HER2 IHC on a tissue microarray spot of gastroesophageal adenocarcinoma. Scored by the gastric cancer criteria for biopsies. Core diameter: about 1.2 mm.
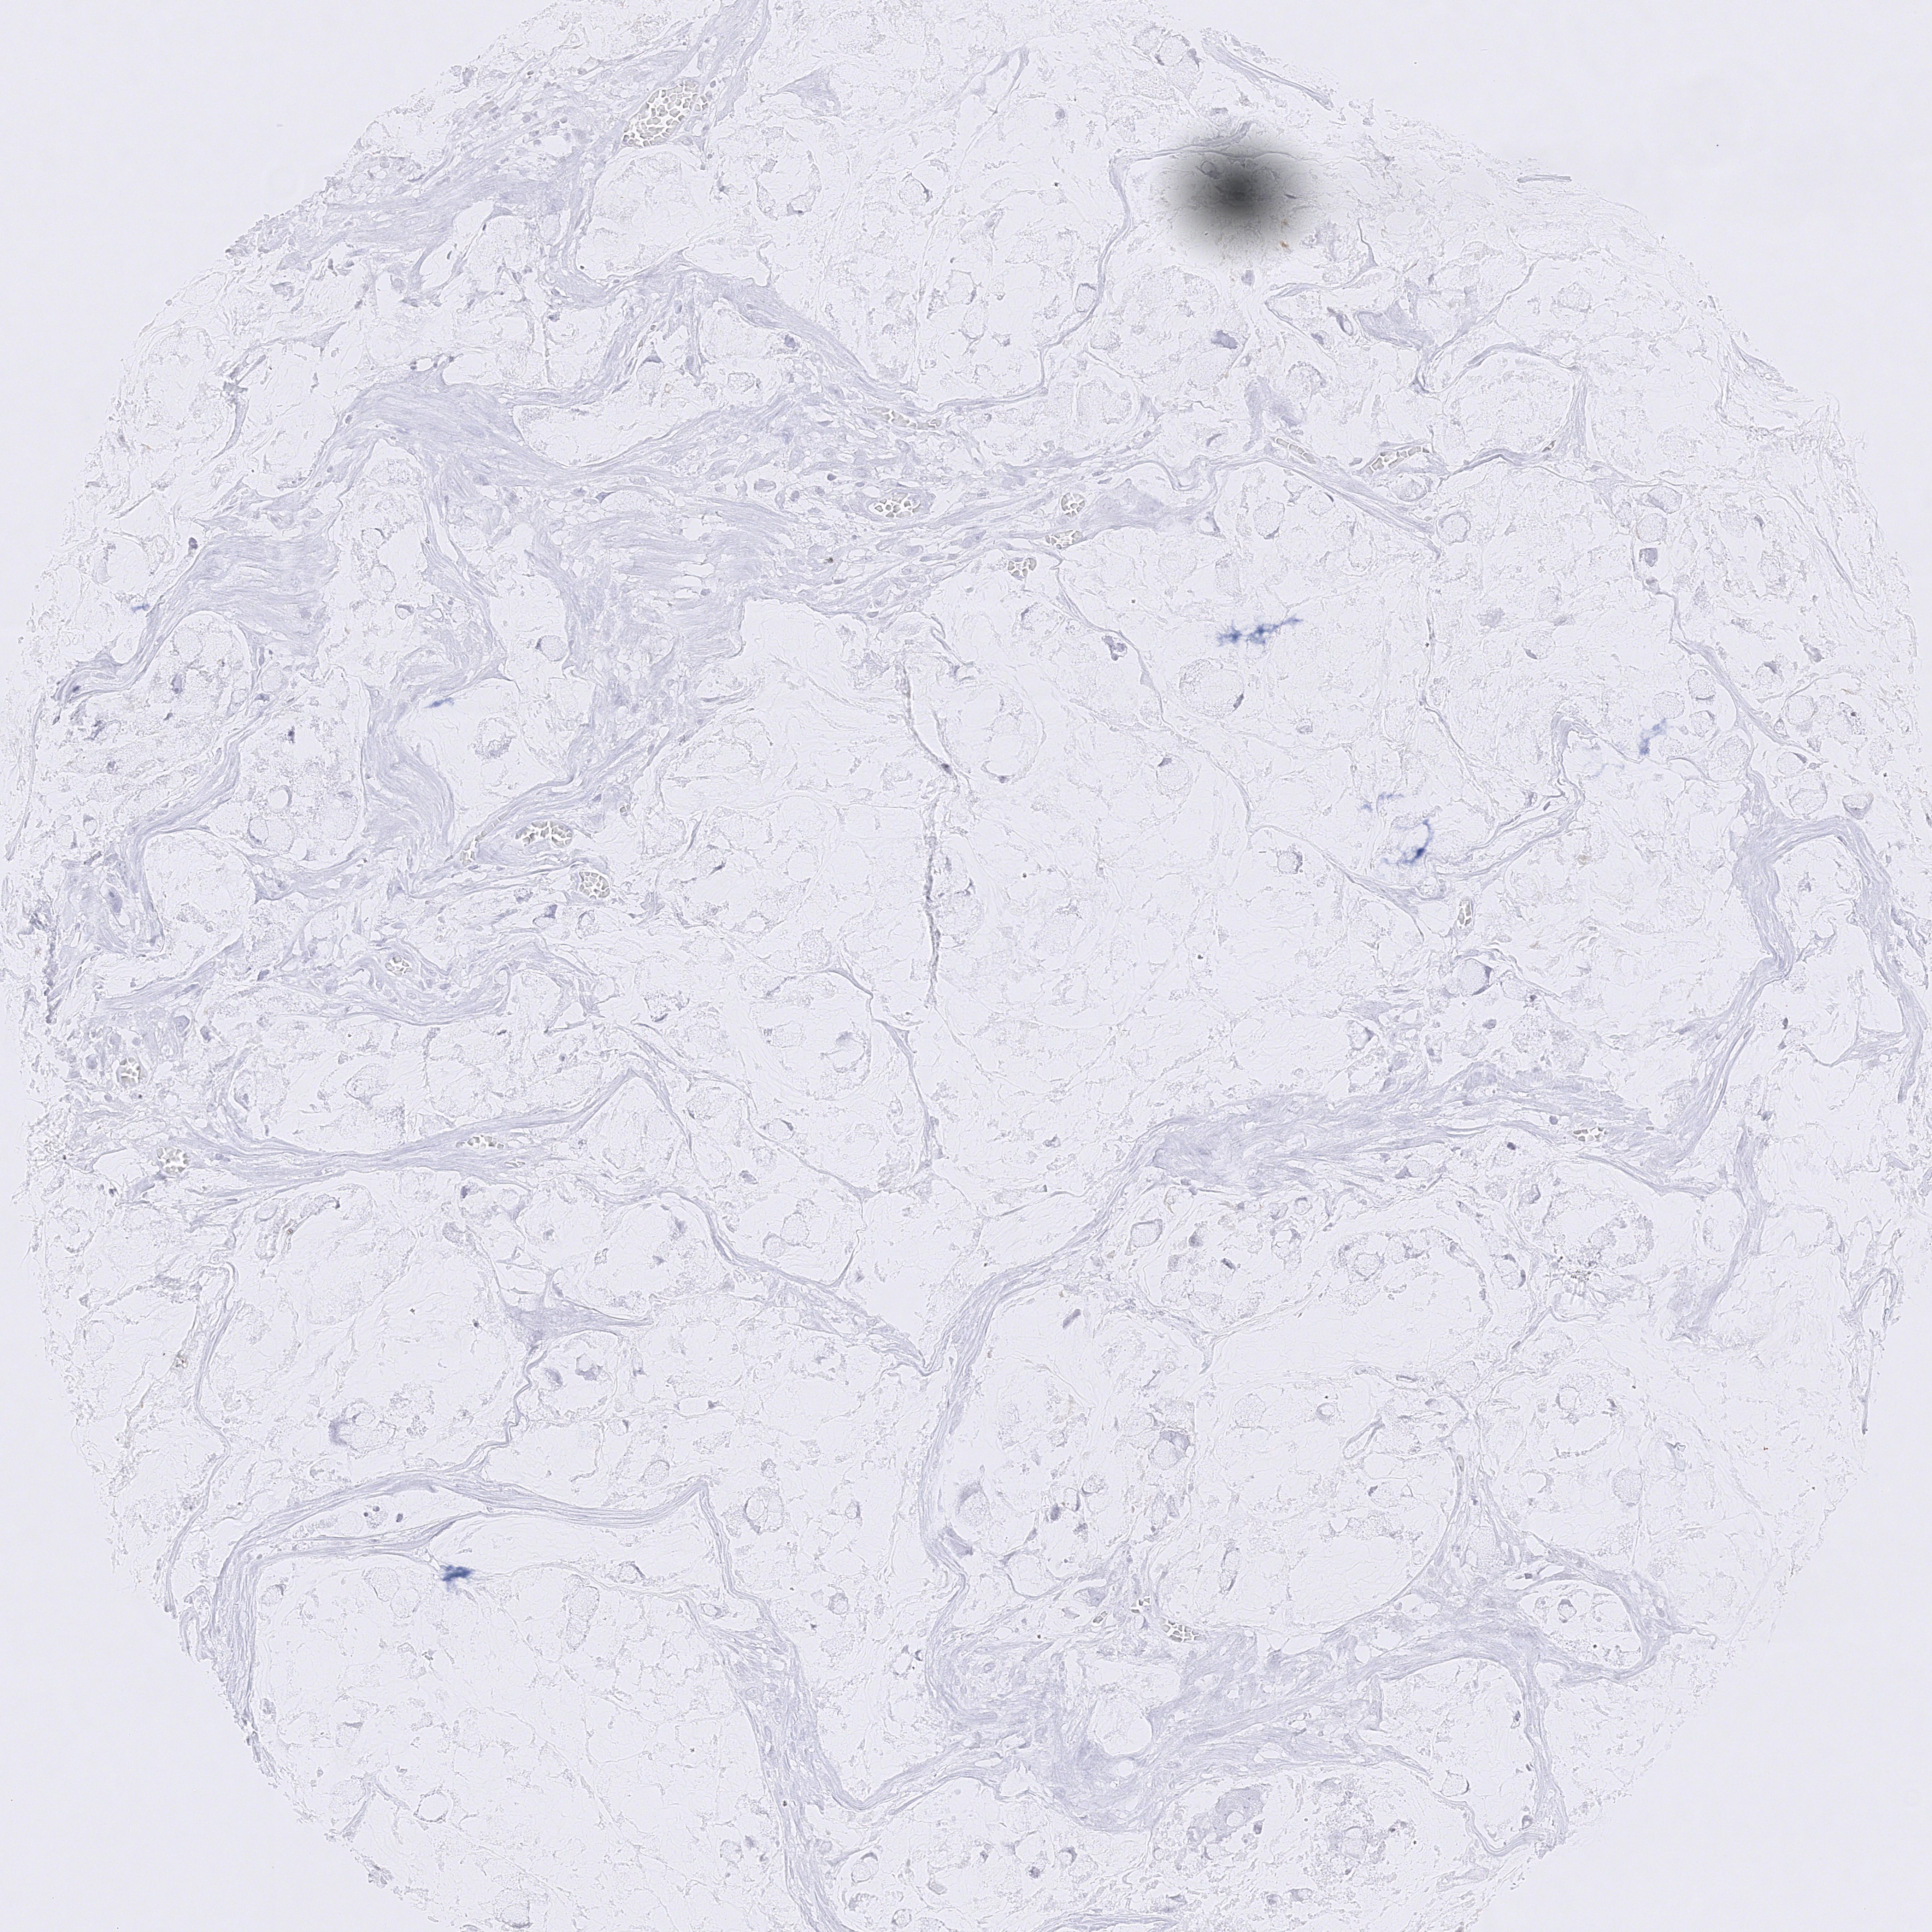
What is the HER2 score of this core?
Negative for HER2 by immunohistochemistry (score 0).